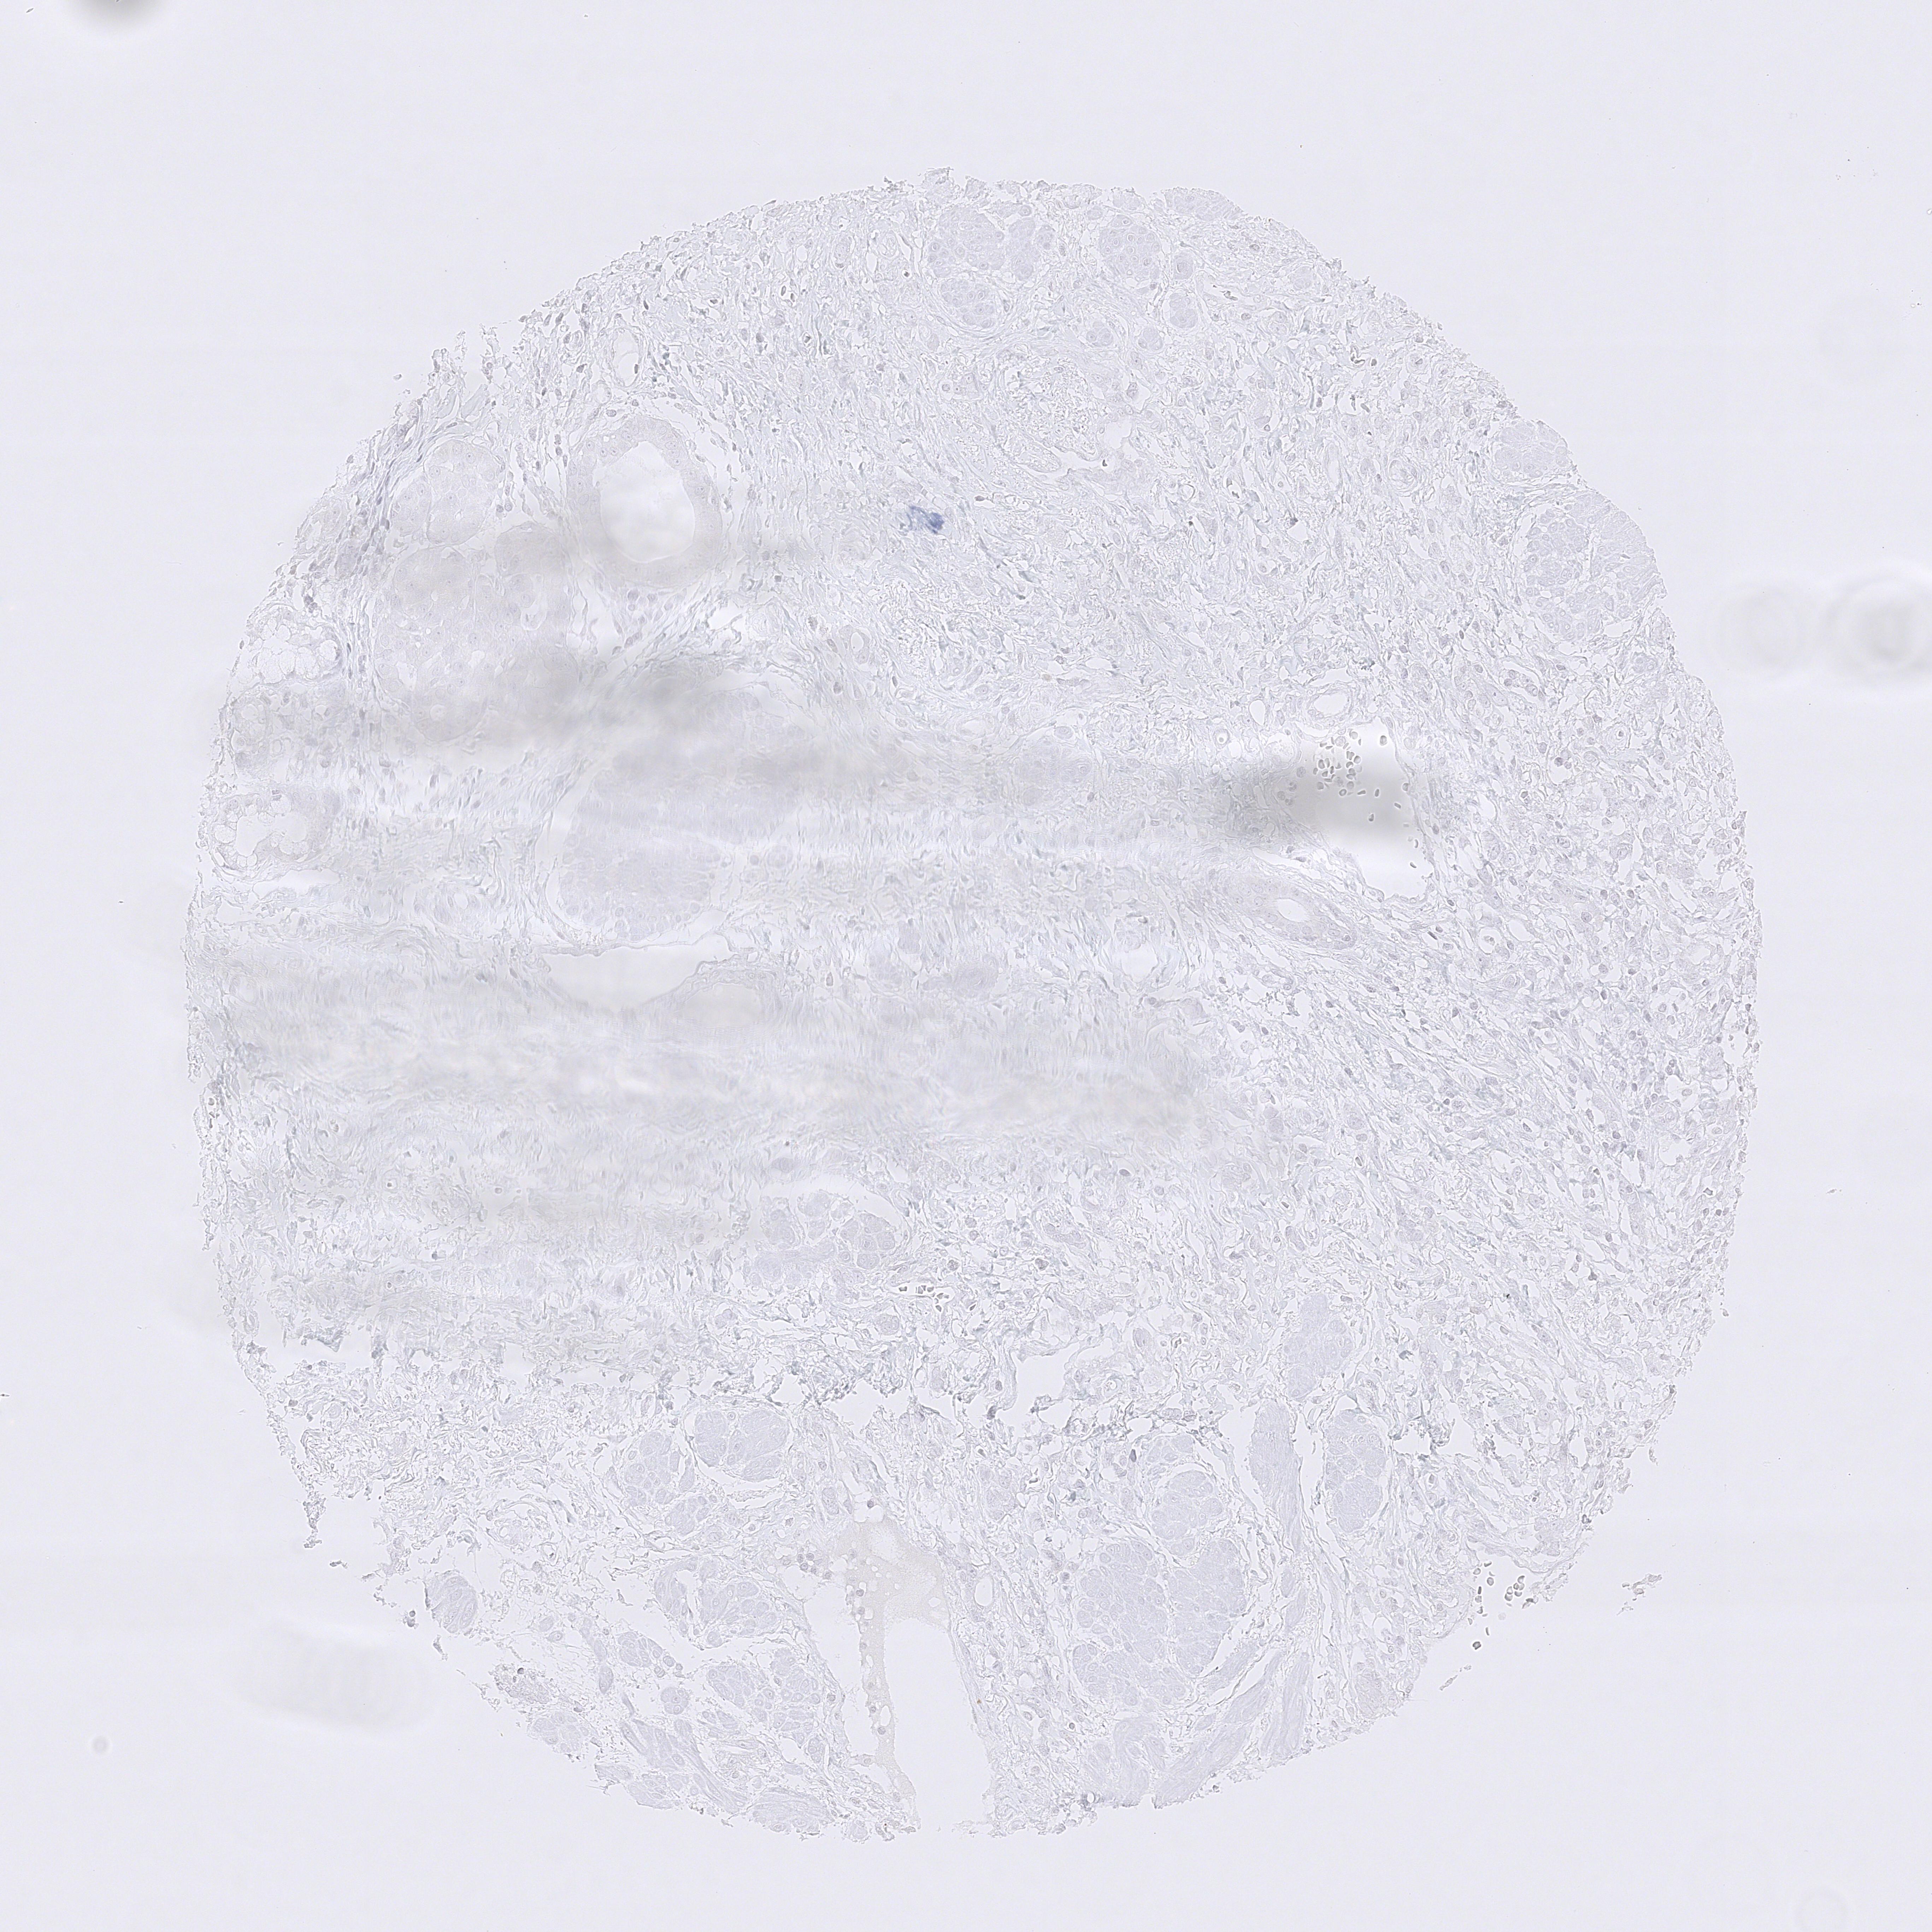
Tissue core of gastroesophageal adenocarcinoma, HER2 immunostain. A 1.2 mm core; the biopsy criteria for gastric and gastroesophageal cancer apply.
HER2 IHC score: 0 (negative).